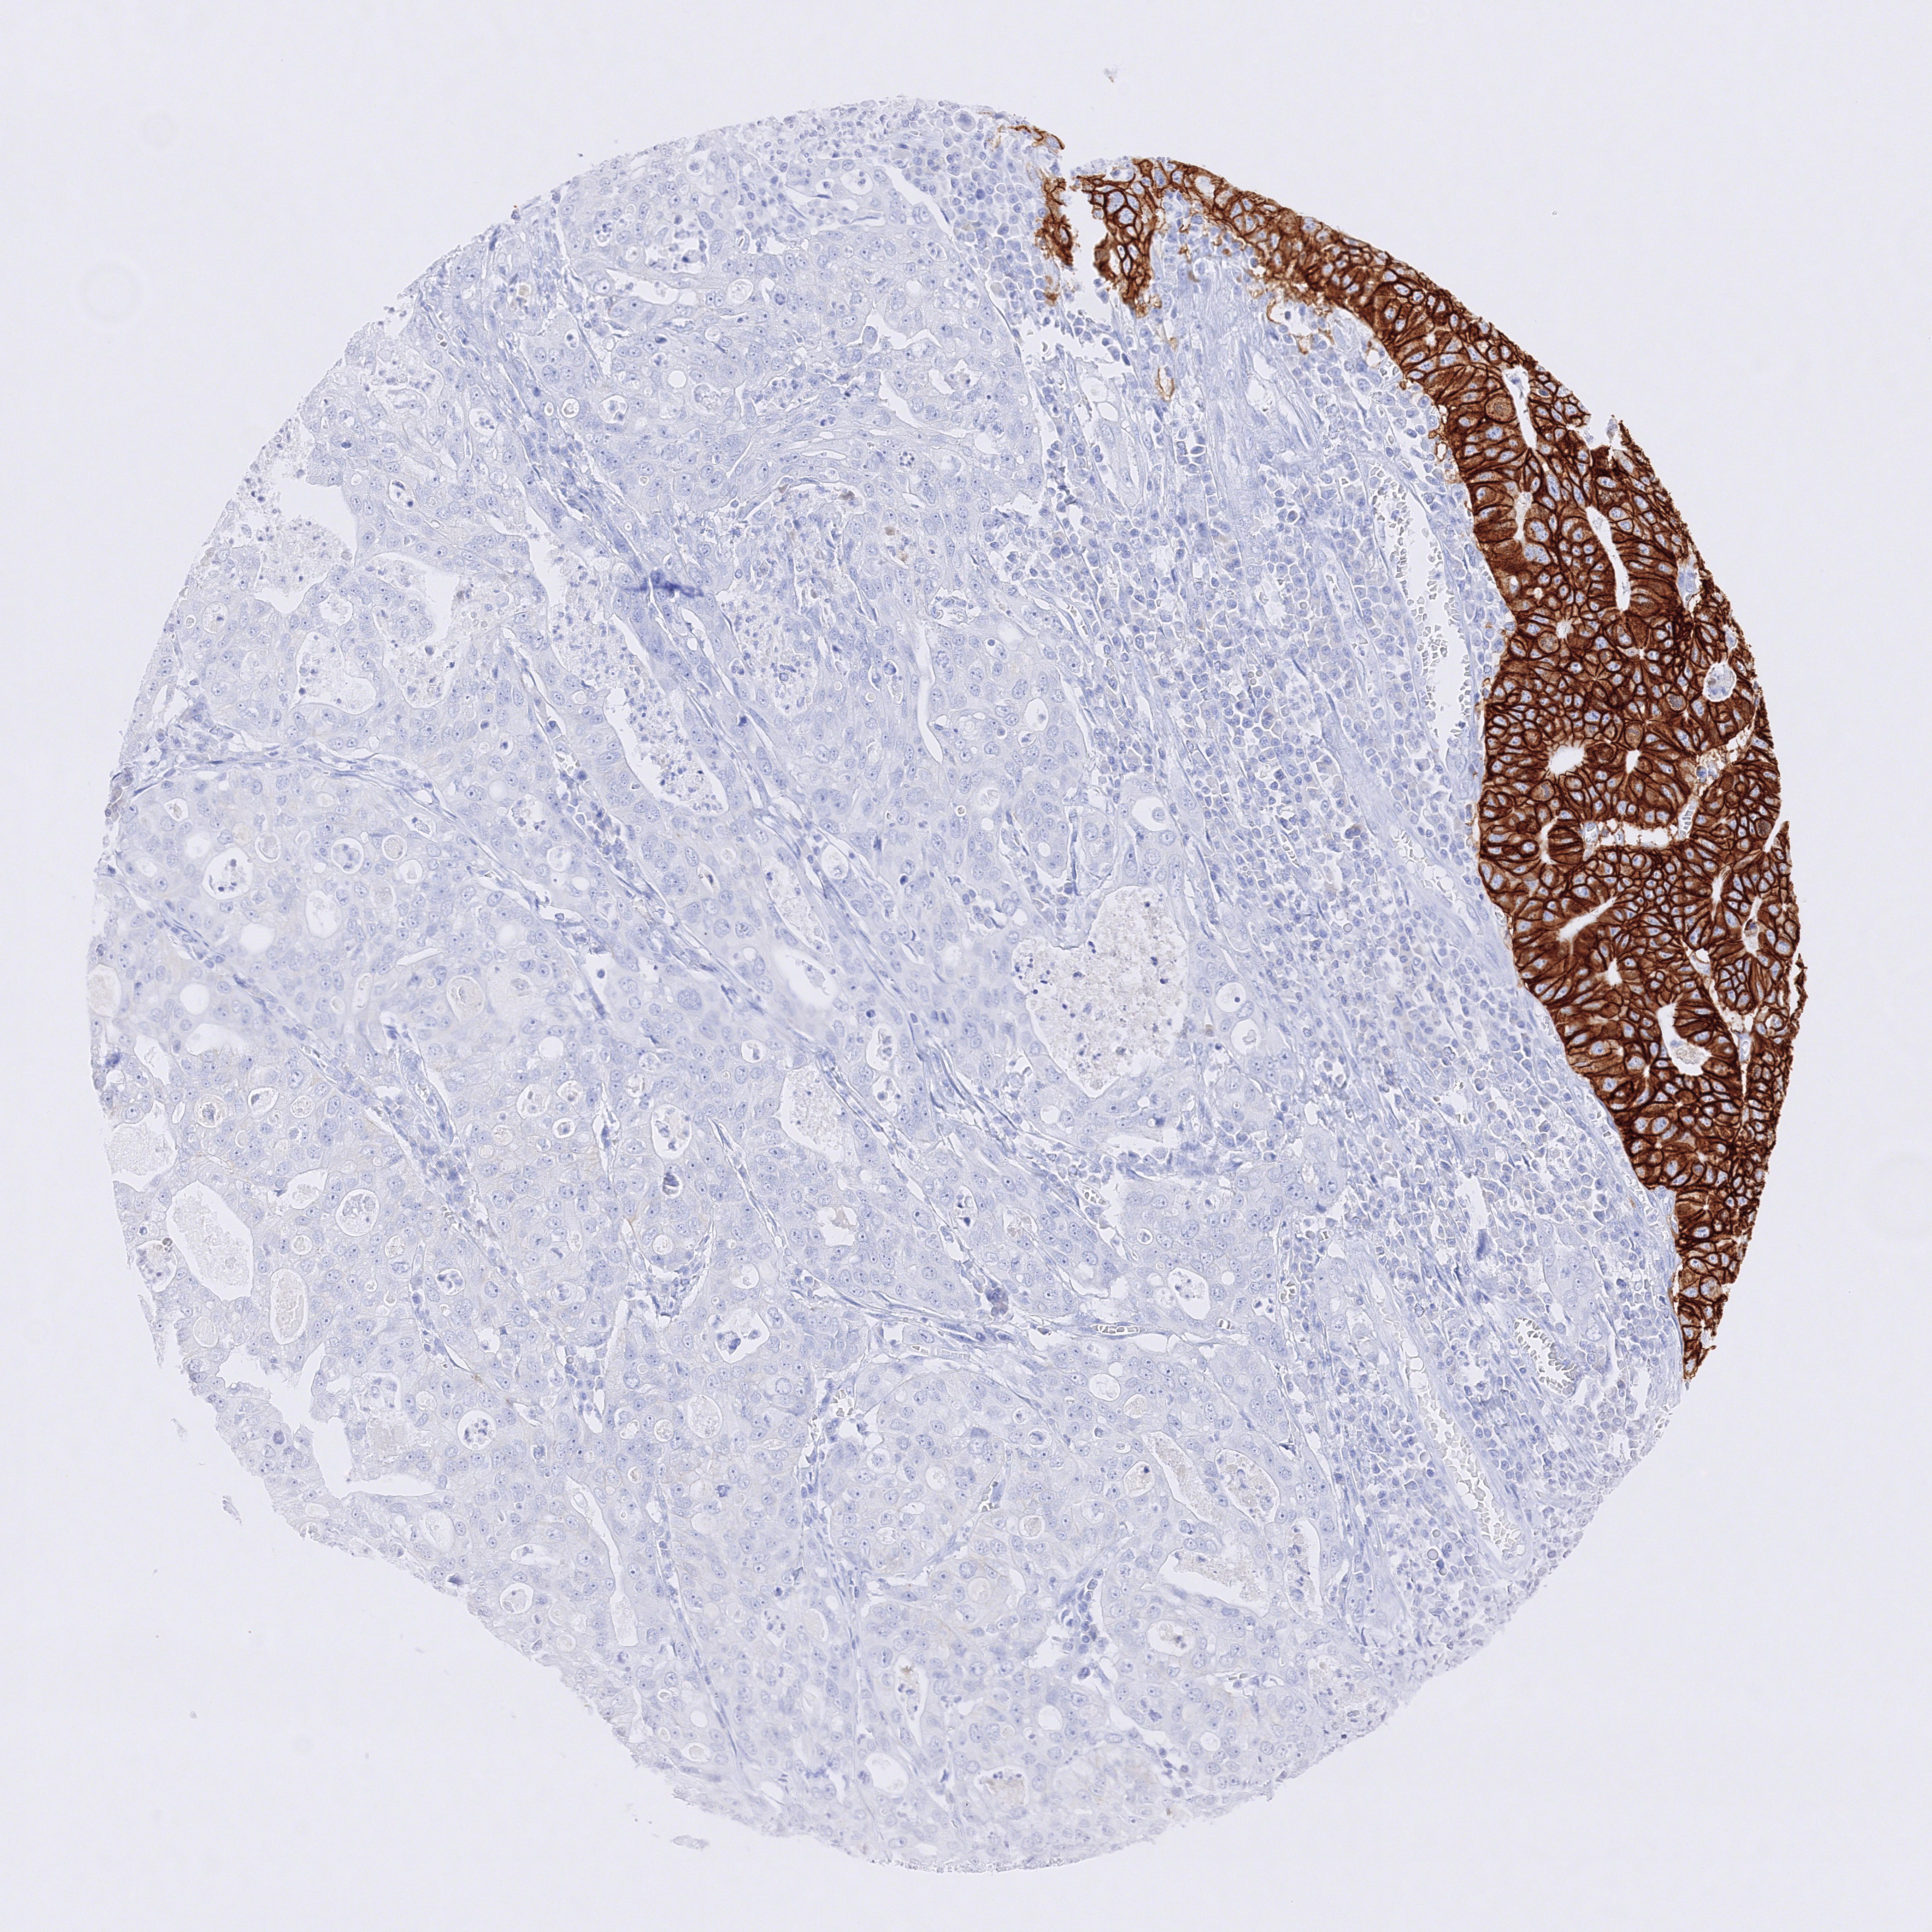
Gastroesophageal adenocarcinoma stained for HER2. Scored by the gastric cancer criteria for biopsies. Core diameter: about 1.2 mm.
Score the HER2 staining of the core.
IHC score: 3+, positive. This score means strong complete, basolateral or lateral membrane staining in a group of at least 5 tumor cells.